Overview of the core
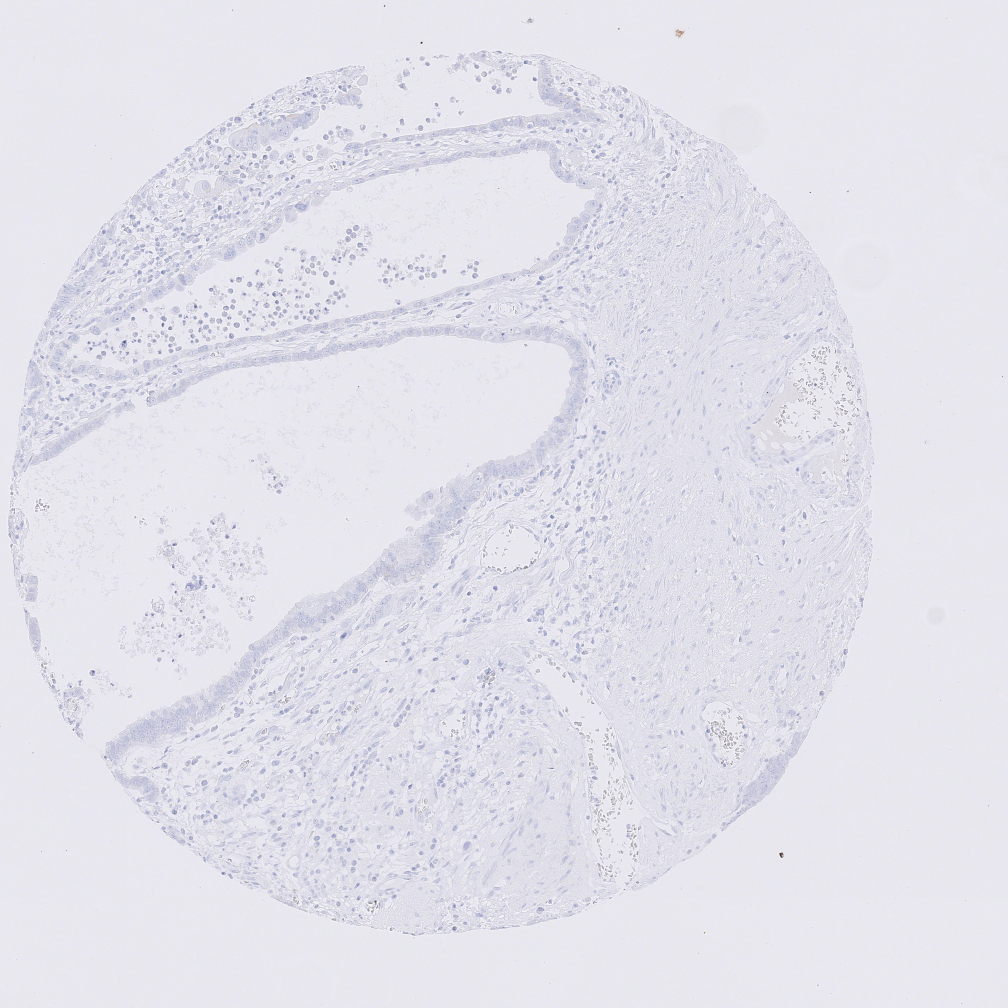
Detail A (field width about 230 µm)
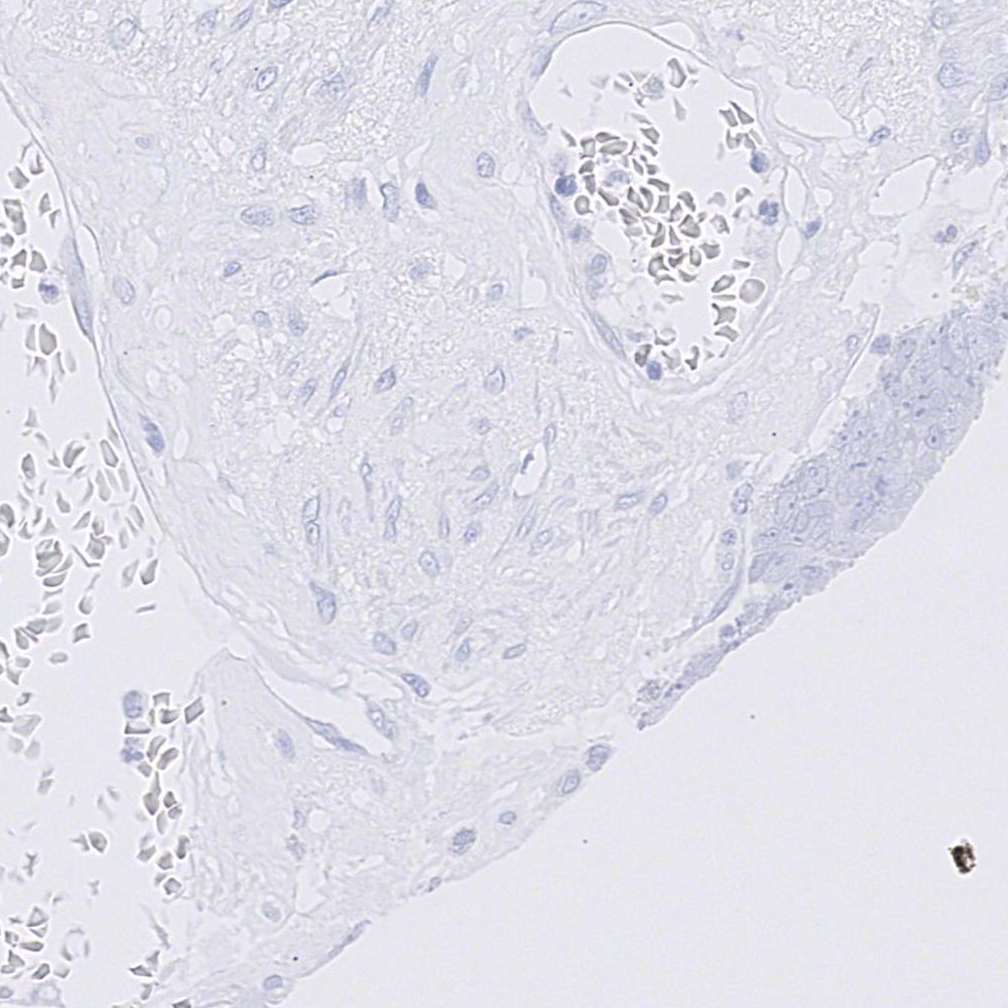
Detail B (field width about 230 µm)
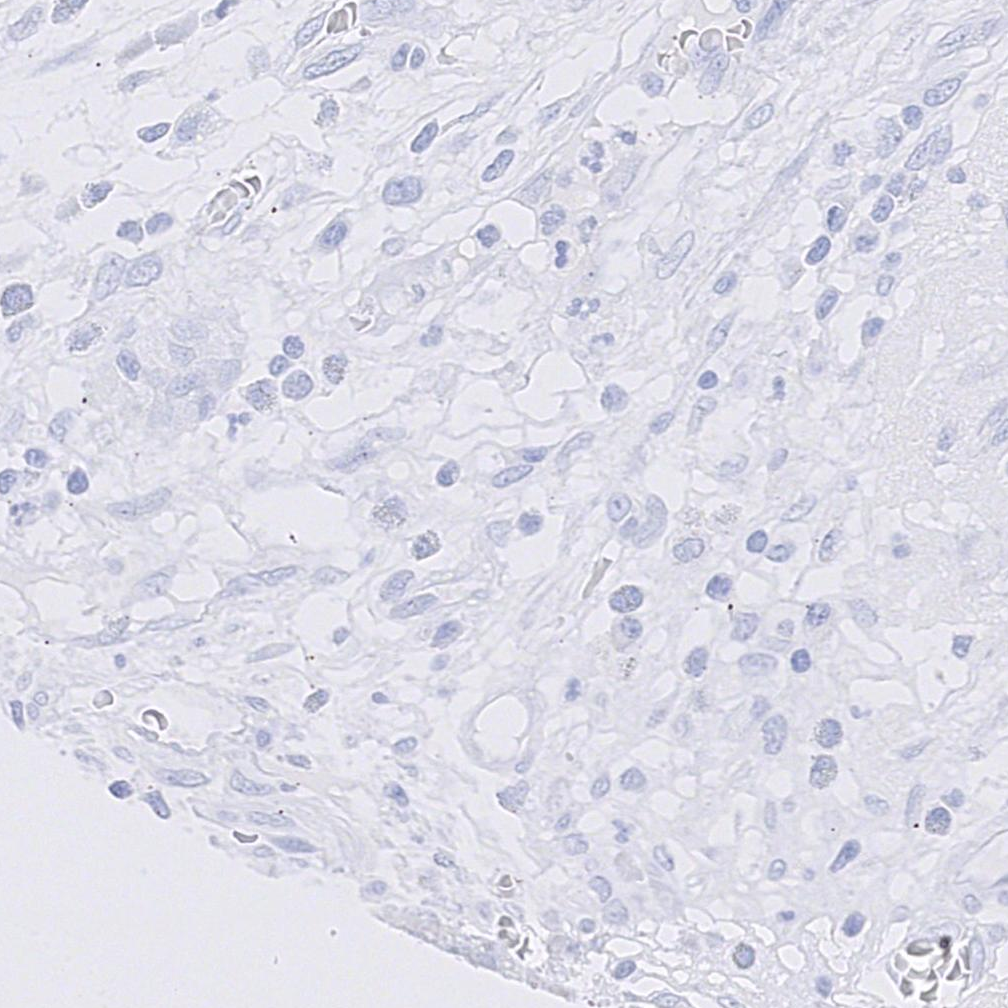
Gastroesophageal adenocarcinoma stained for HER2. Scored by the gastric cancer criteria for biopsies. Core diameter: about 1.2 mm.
IHC score: 0
Interpretation: negative